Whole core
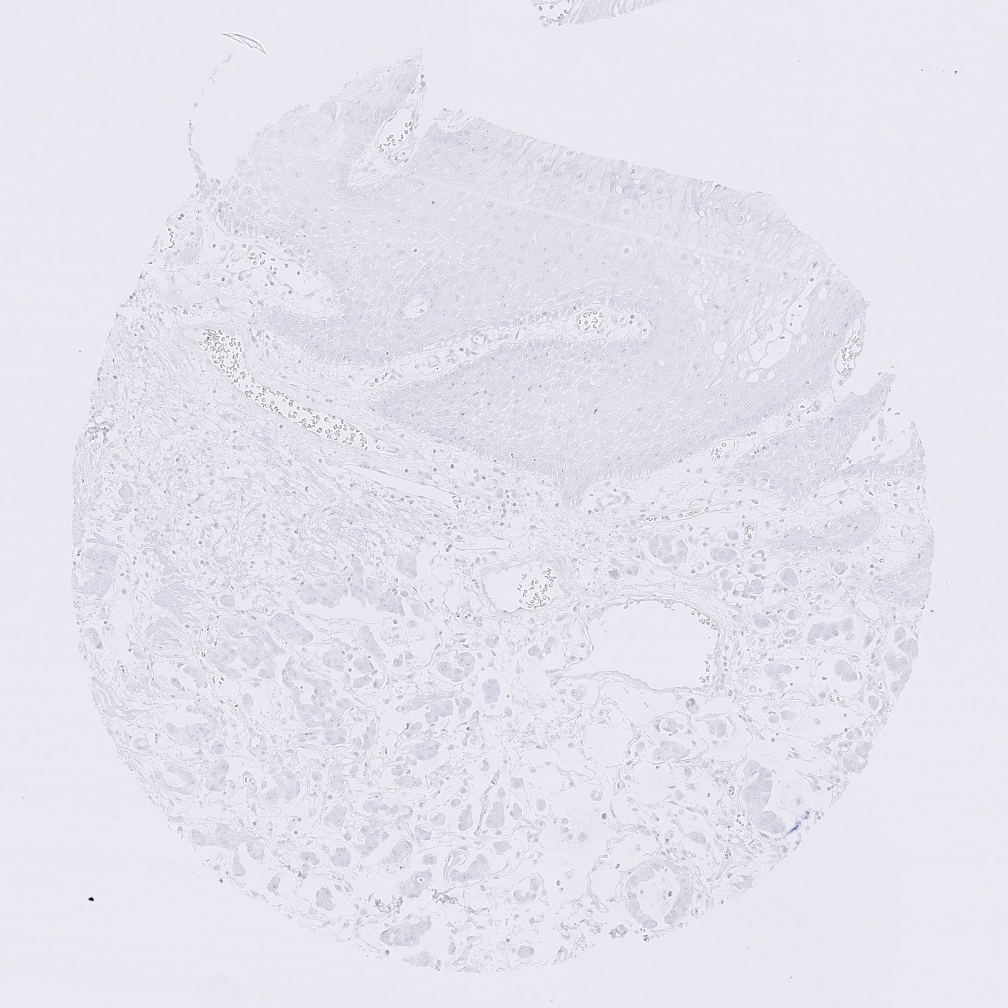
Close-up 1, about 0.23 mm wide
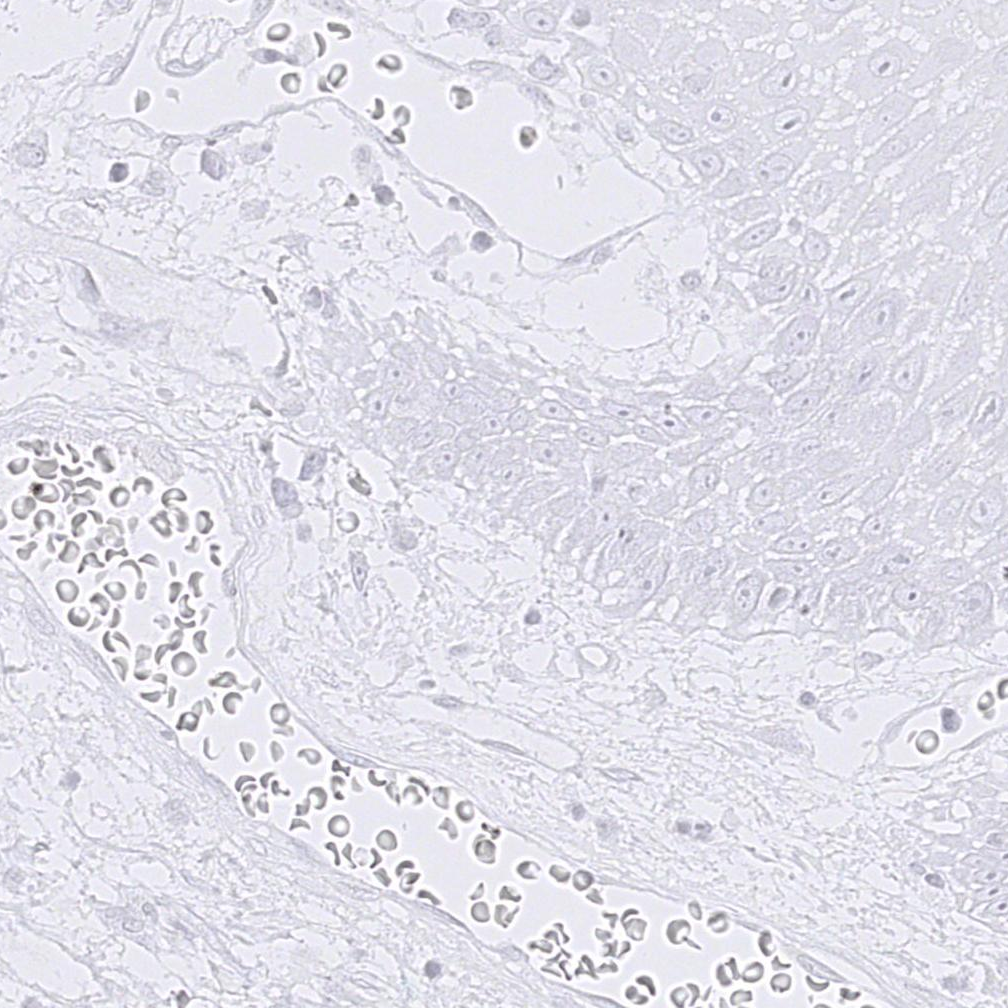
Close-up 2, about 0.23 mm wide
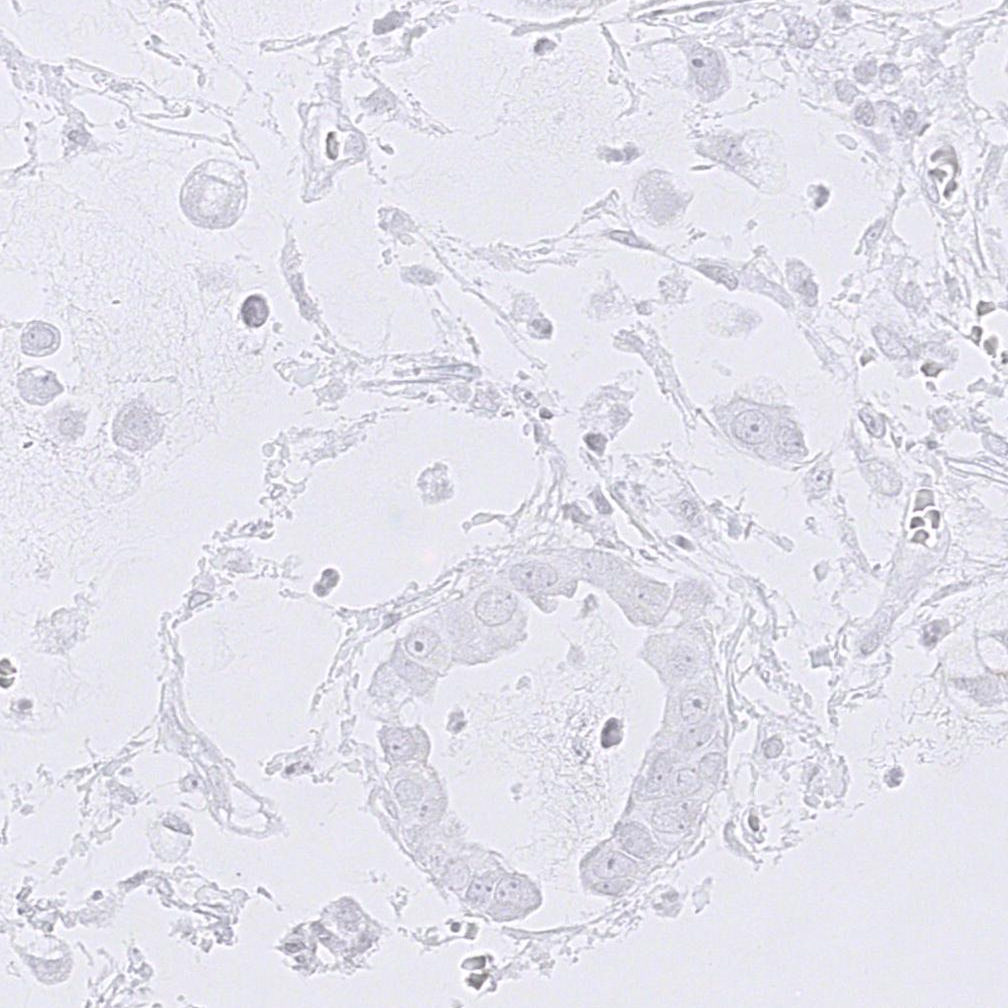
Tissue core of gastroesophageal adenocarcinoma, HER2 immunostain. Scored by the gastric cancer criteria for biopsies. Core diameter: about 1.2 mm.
HER2 score: 0
Interpretation: negative